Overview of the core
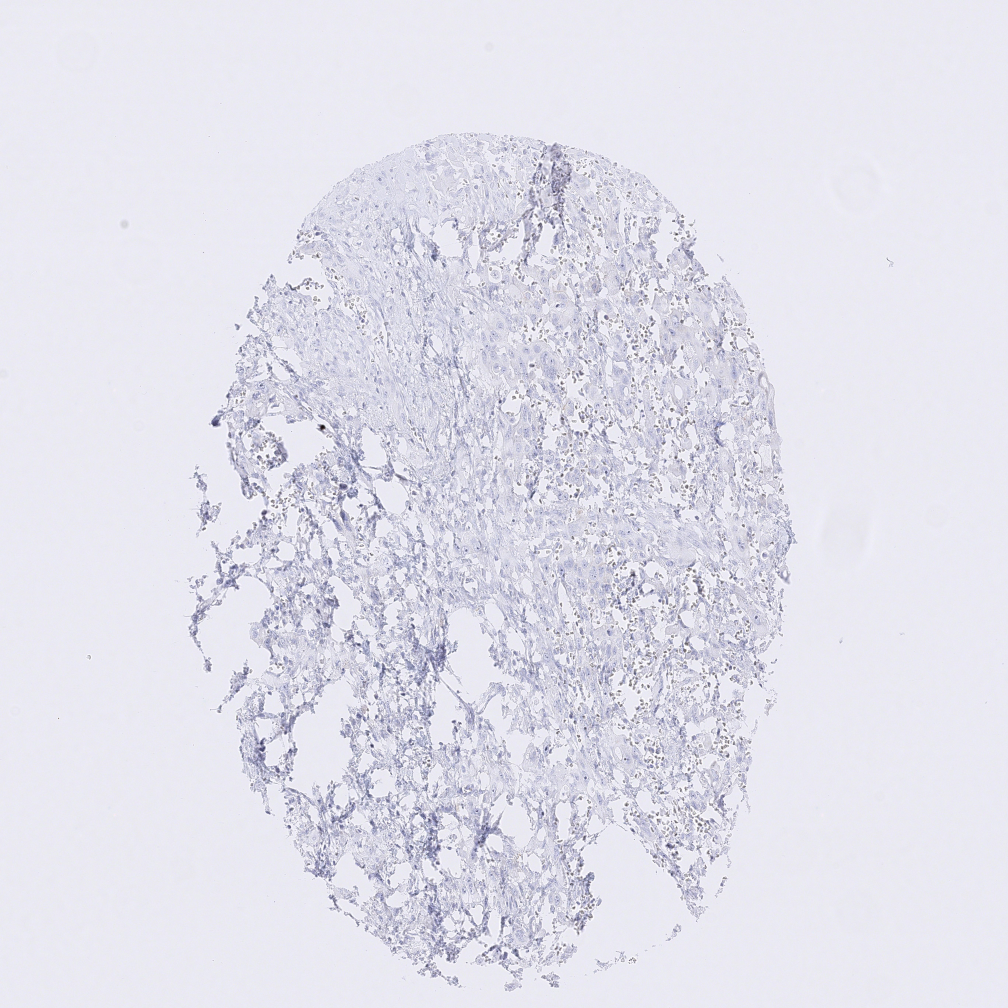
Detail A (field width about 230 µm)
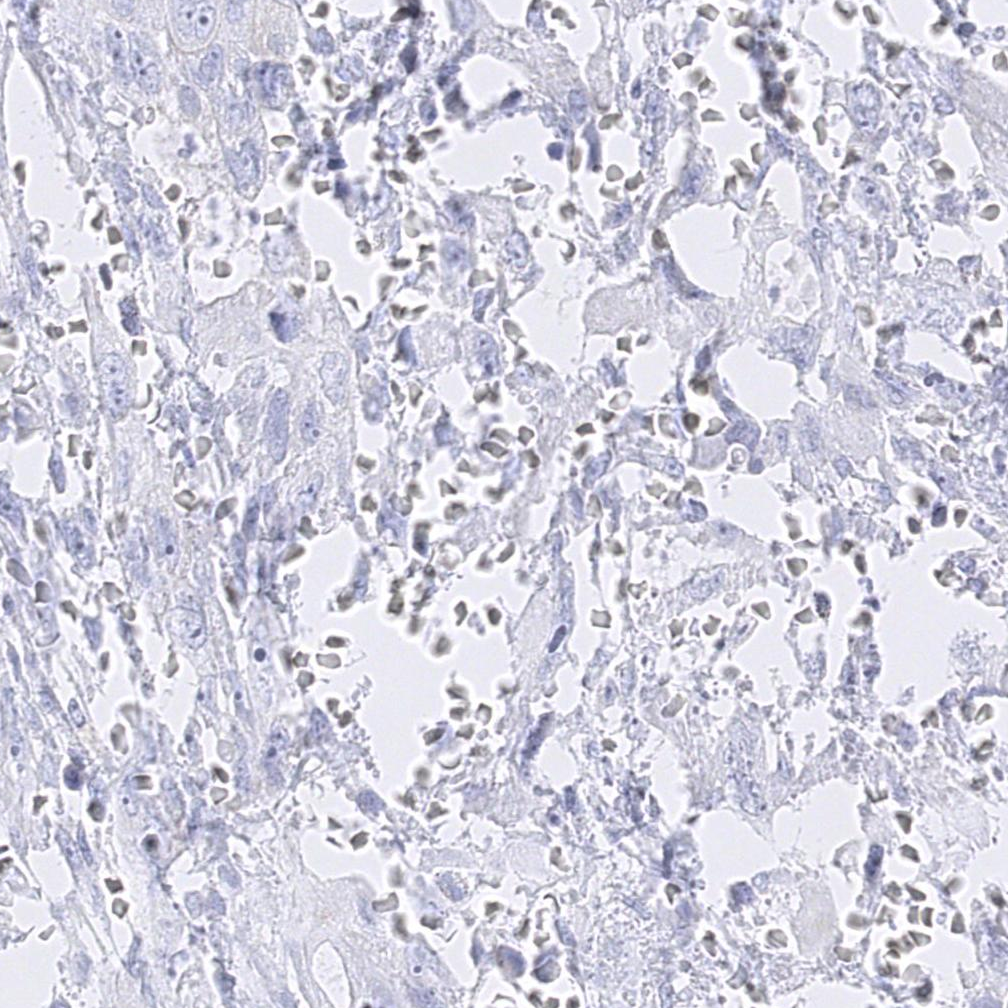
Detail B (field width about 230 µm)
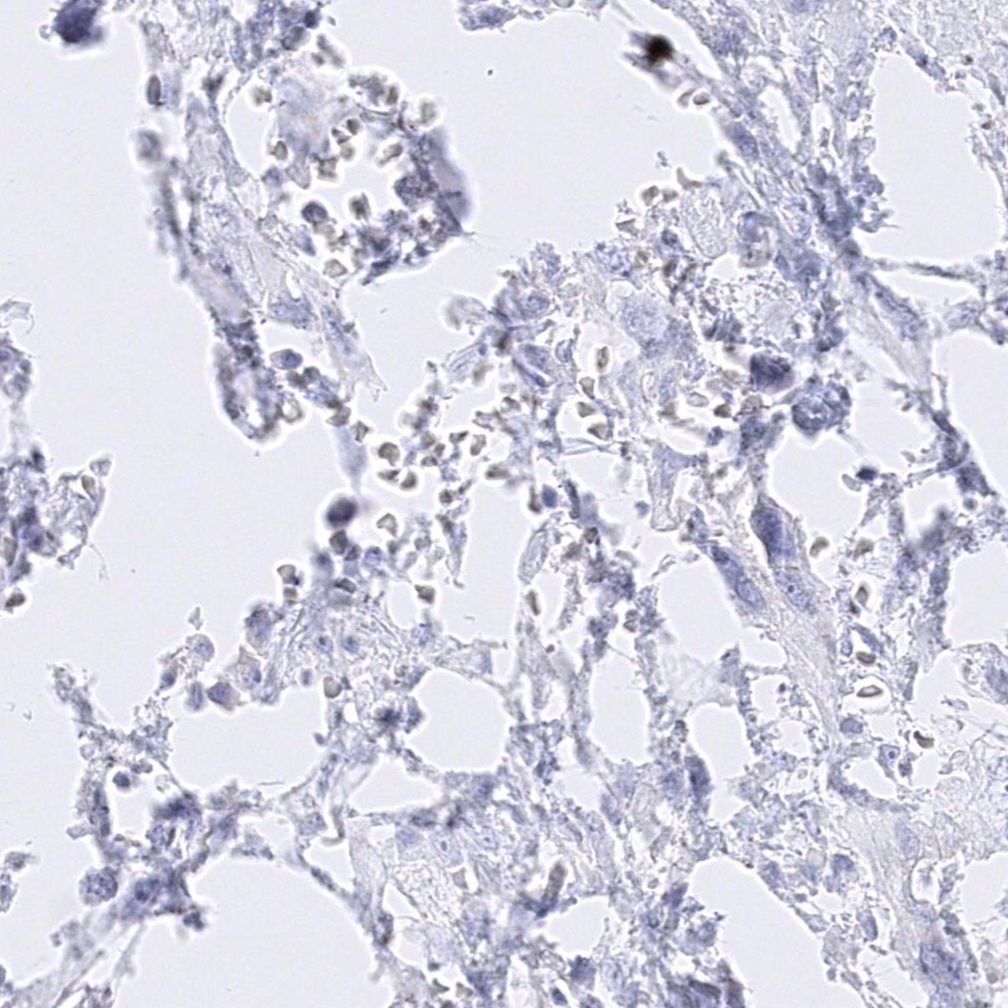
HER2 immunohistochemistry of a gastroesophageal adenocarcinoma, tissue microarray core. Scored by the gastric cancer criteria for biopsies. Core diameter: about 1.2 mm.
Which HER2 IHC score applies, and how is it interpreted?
HER2 score: 0 (negative).